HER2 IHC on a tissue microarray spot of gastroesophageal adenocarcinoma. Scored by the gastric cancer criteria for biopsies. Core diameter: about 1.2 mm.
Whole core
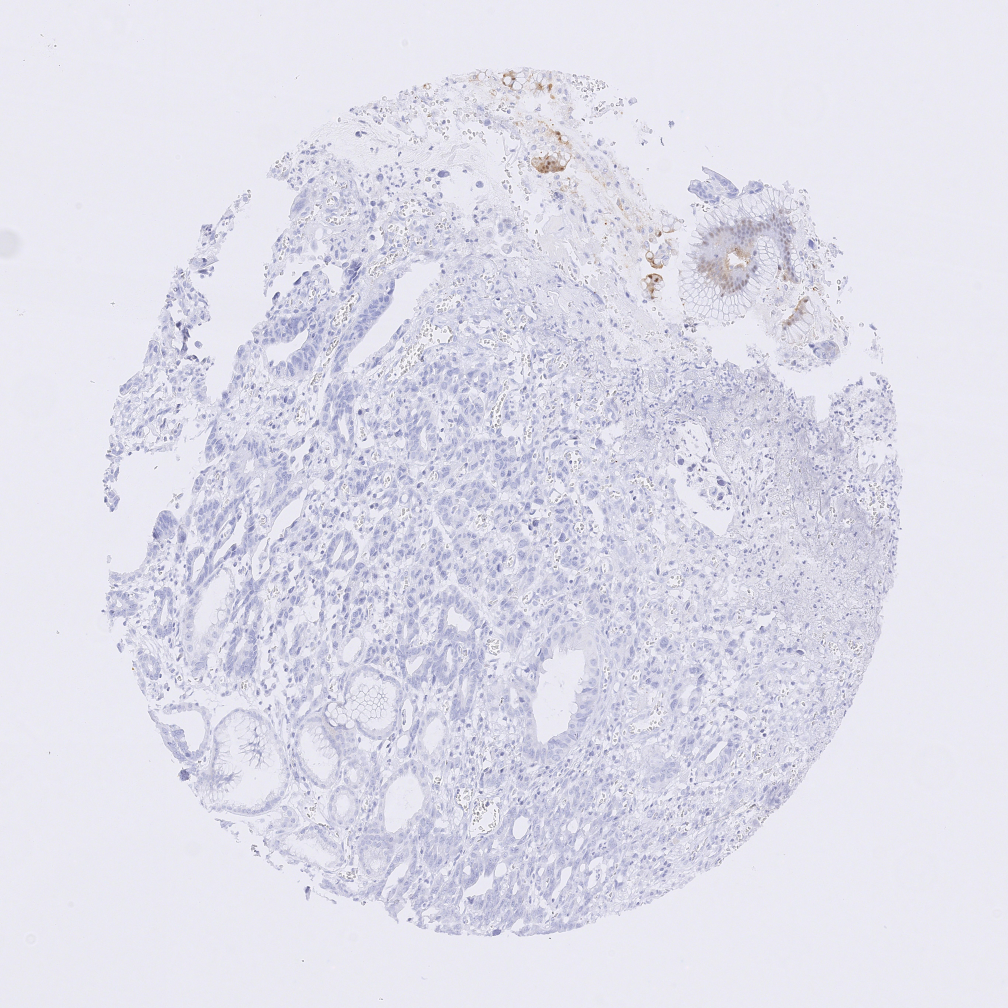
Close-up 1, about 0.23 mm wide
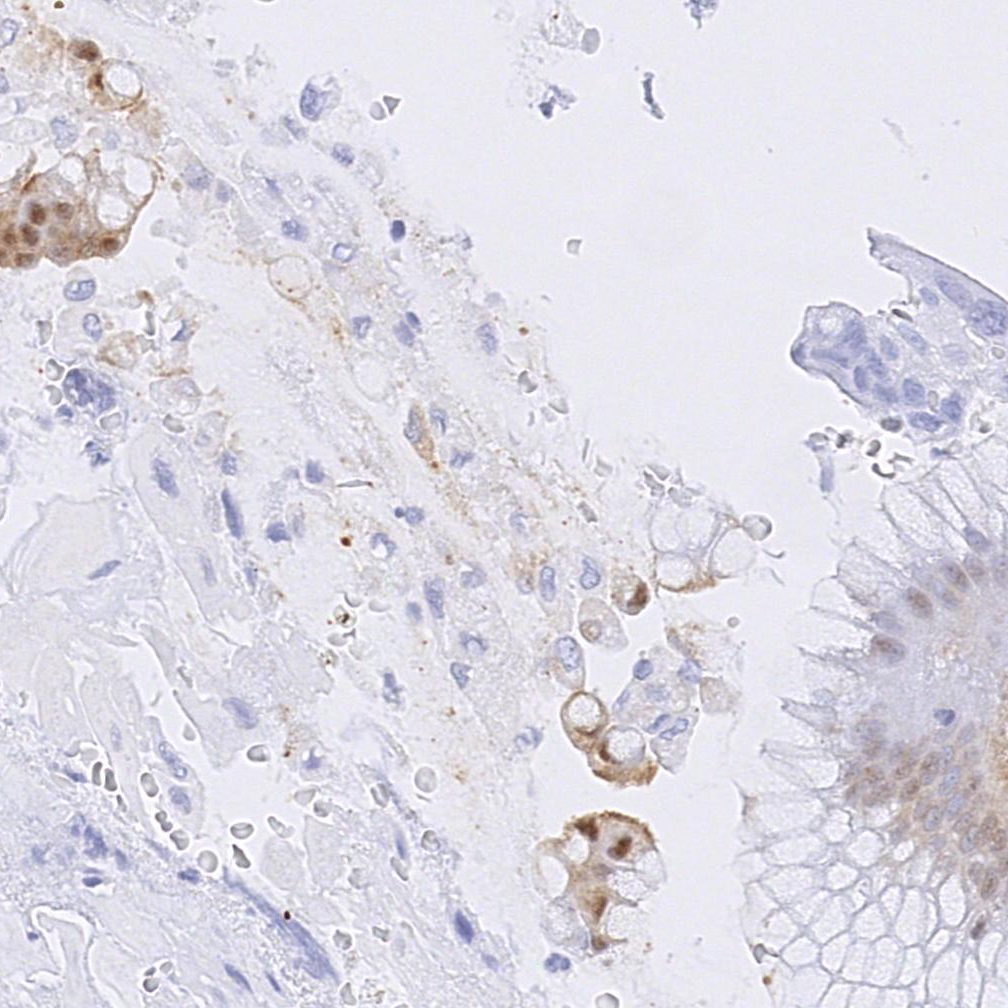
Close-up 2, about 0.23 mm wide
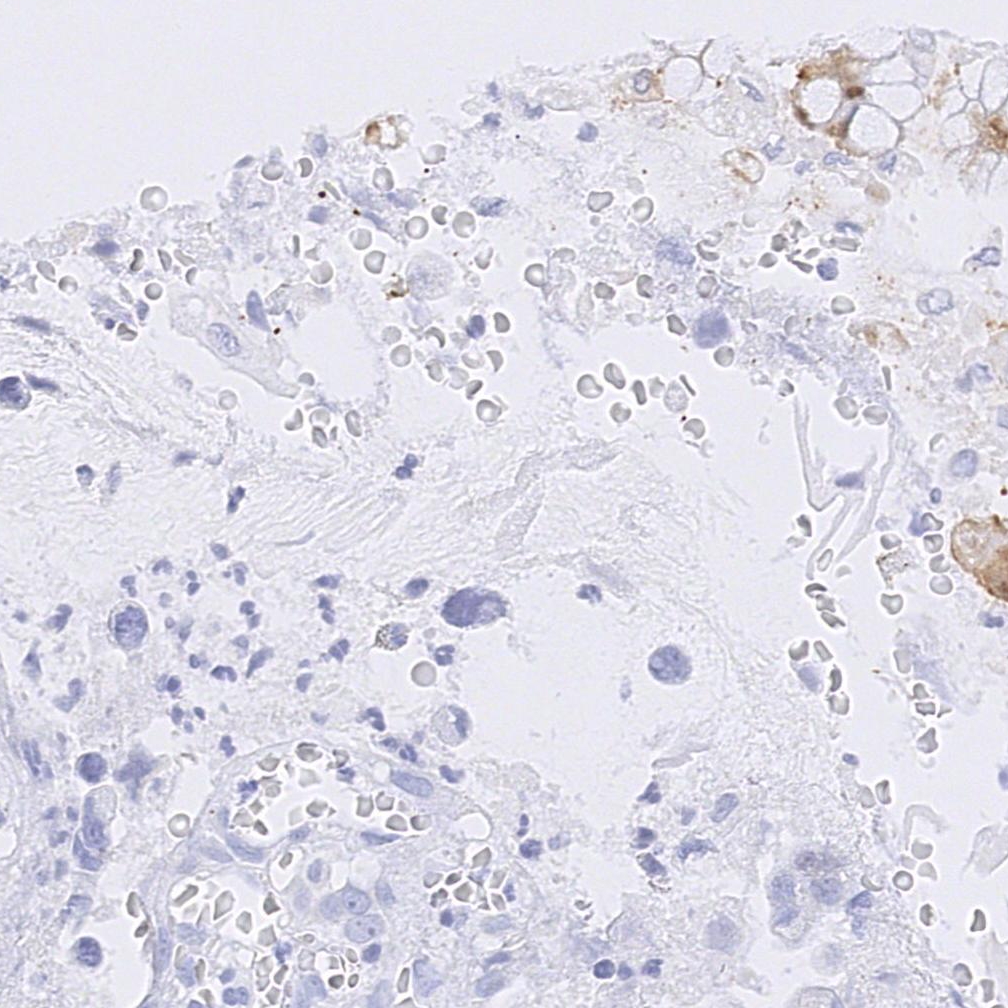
HER2 IHC score: 0
Interpretation: negative